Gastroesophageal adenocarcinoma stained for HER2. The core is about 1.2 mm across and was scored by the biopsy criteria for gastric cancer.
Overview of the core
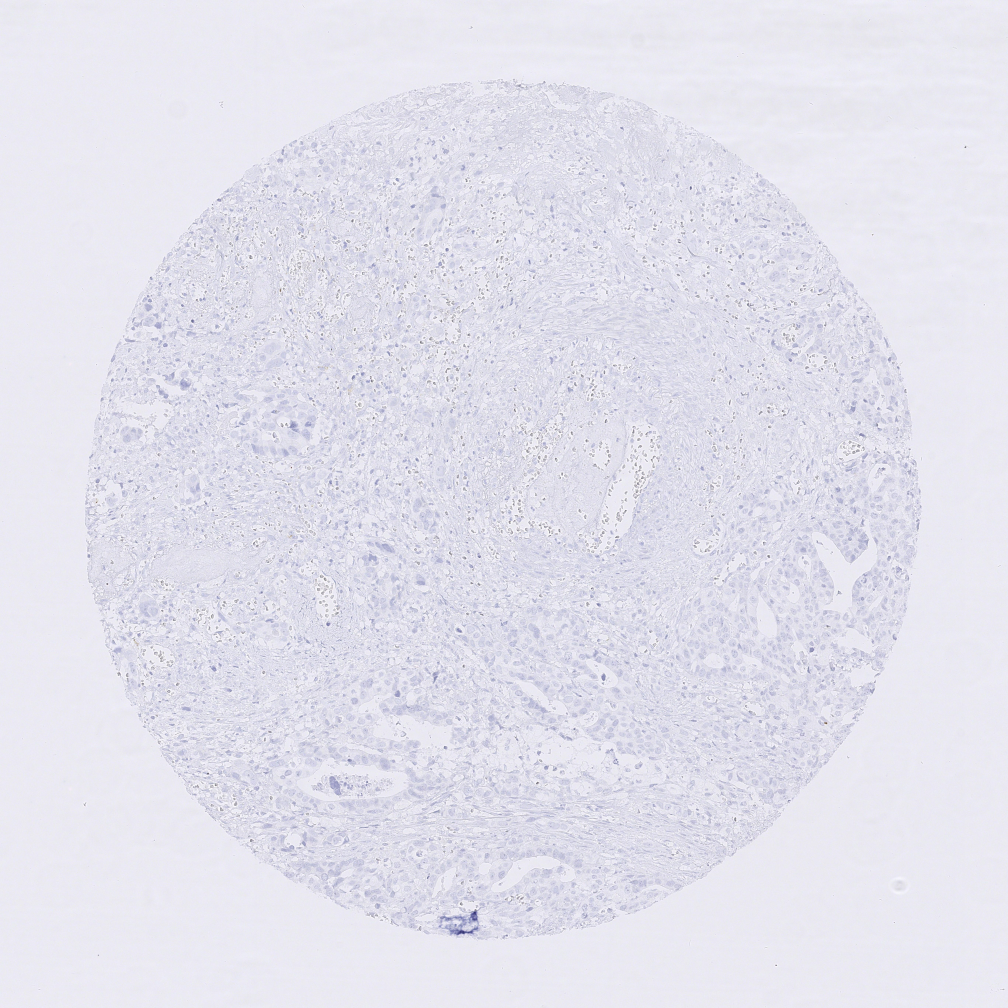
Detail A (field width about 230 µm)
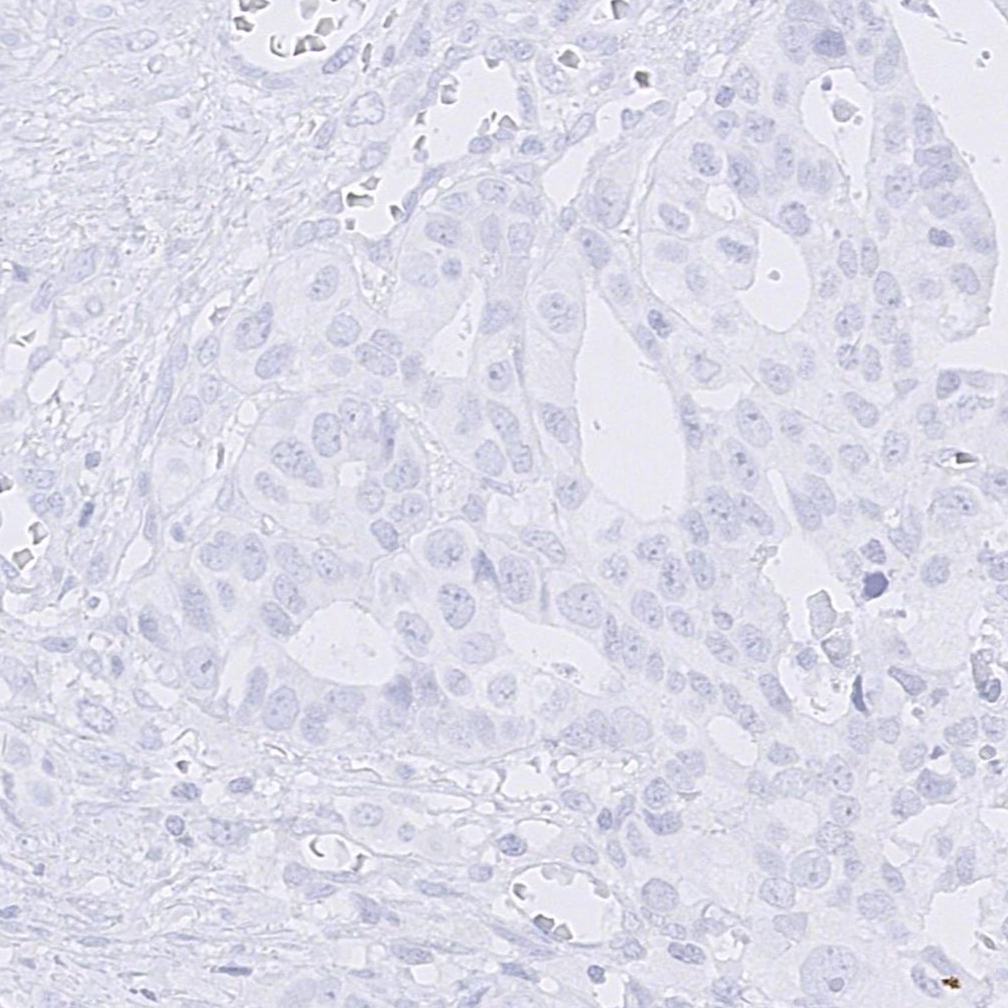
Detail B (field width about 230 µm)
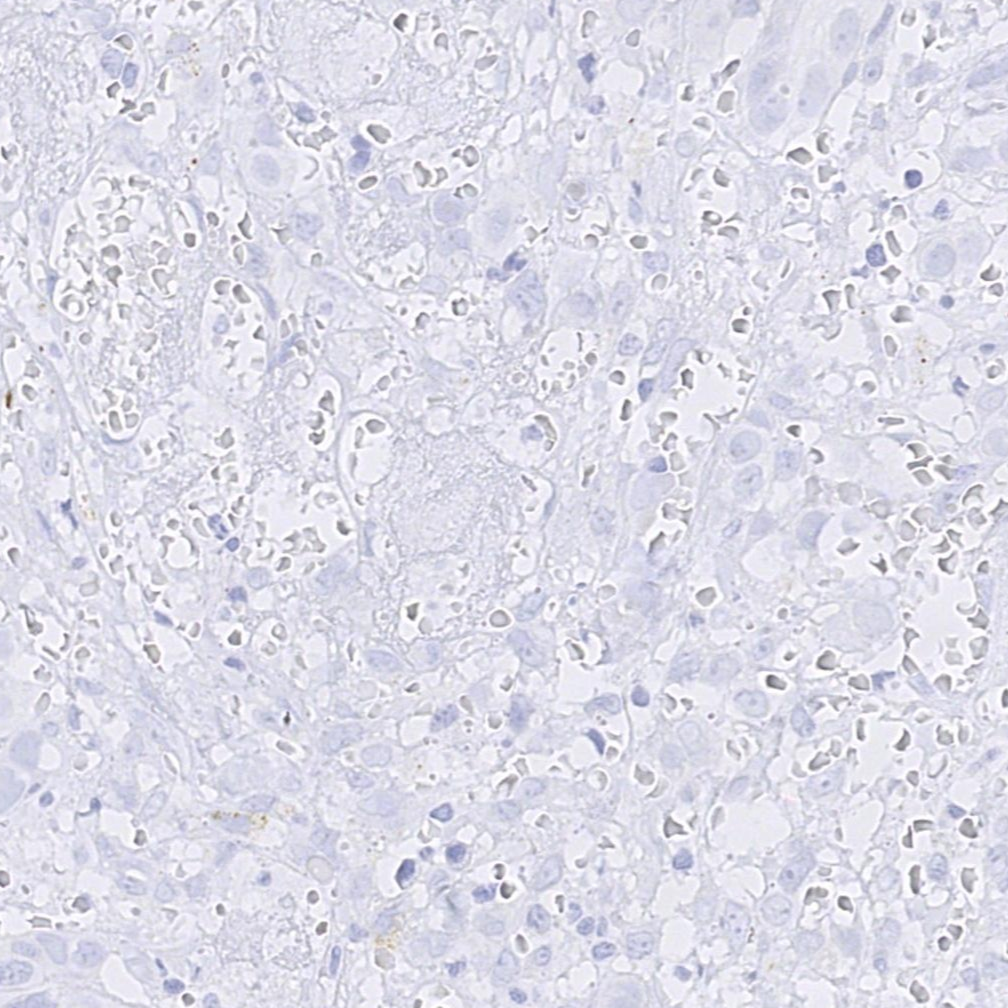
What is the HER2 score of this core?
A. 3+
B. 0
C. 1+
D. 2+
B. 0